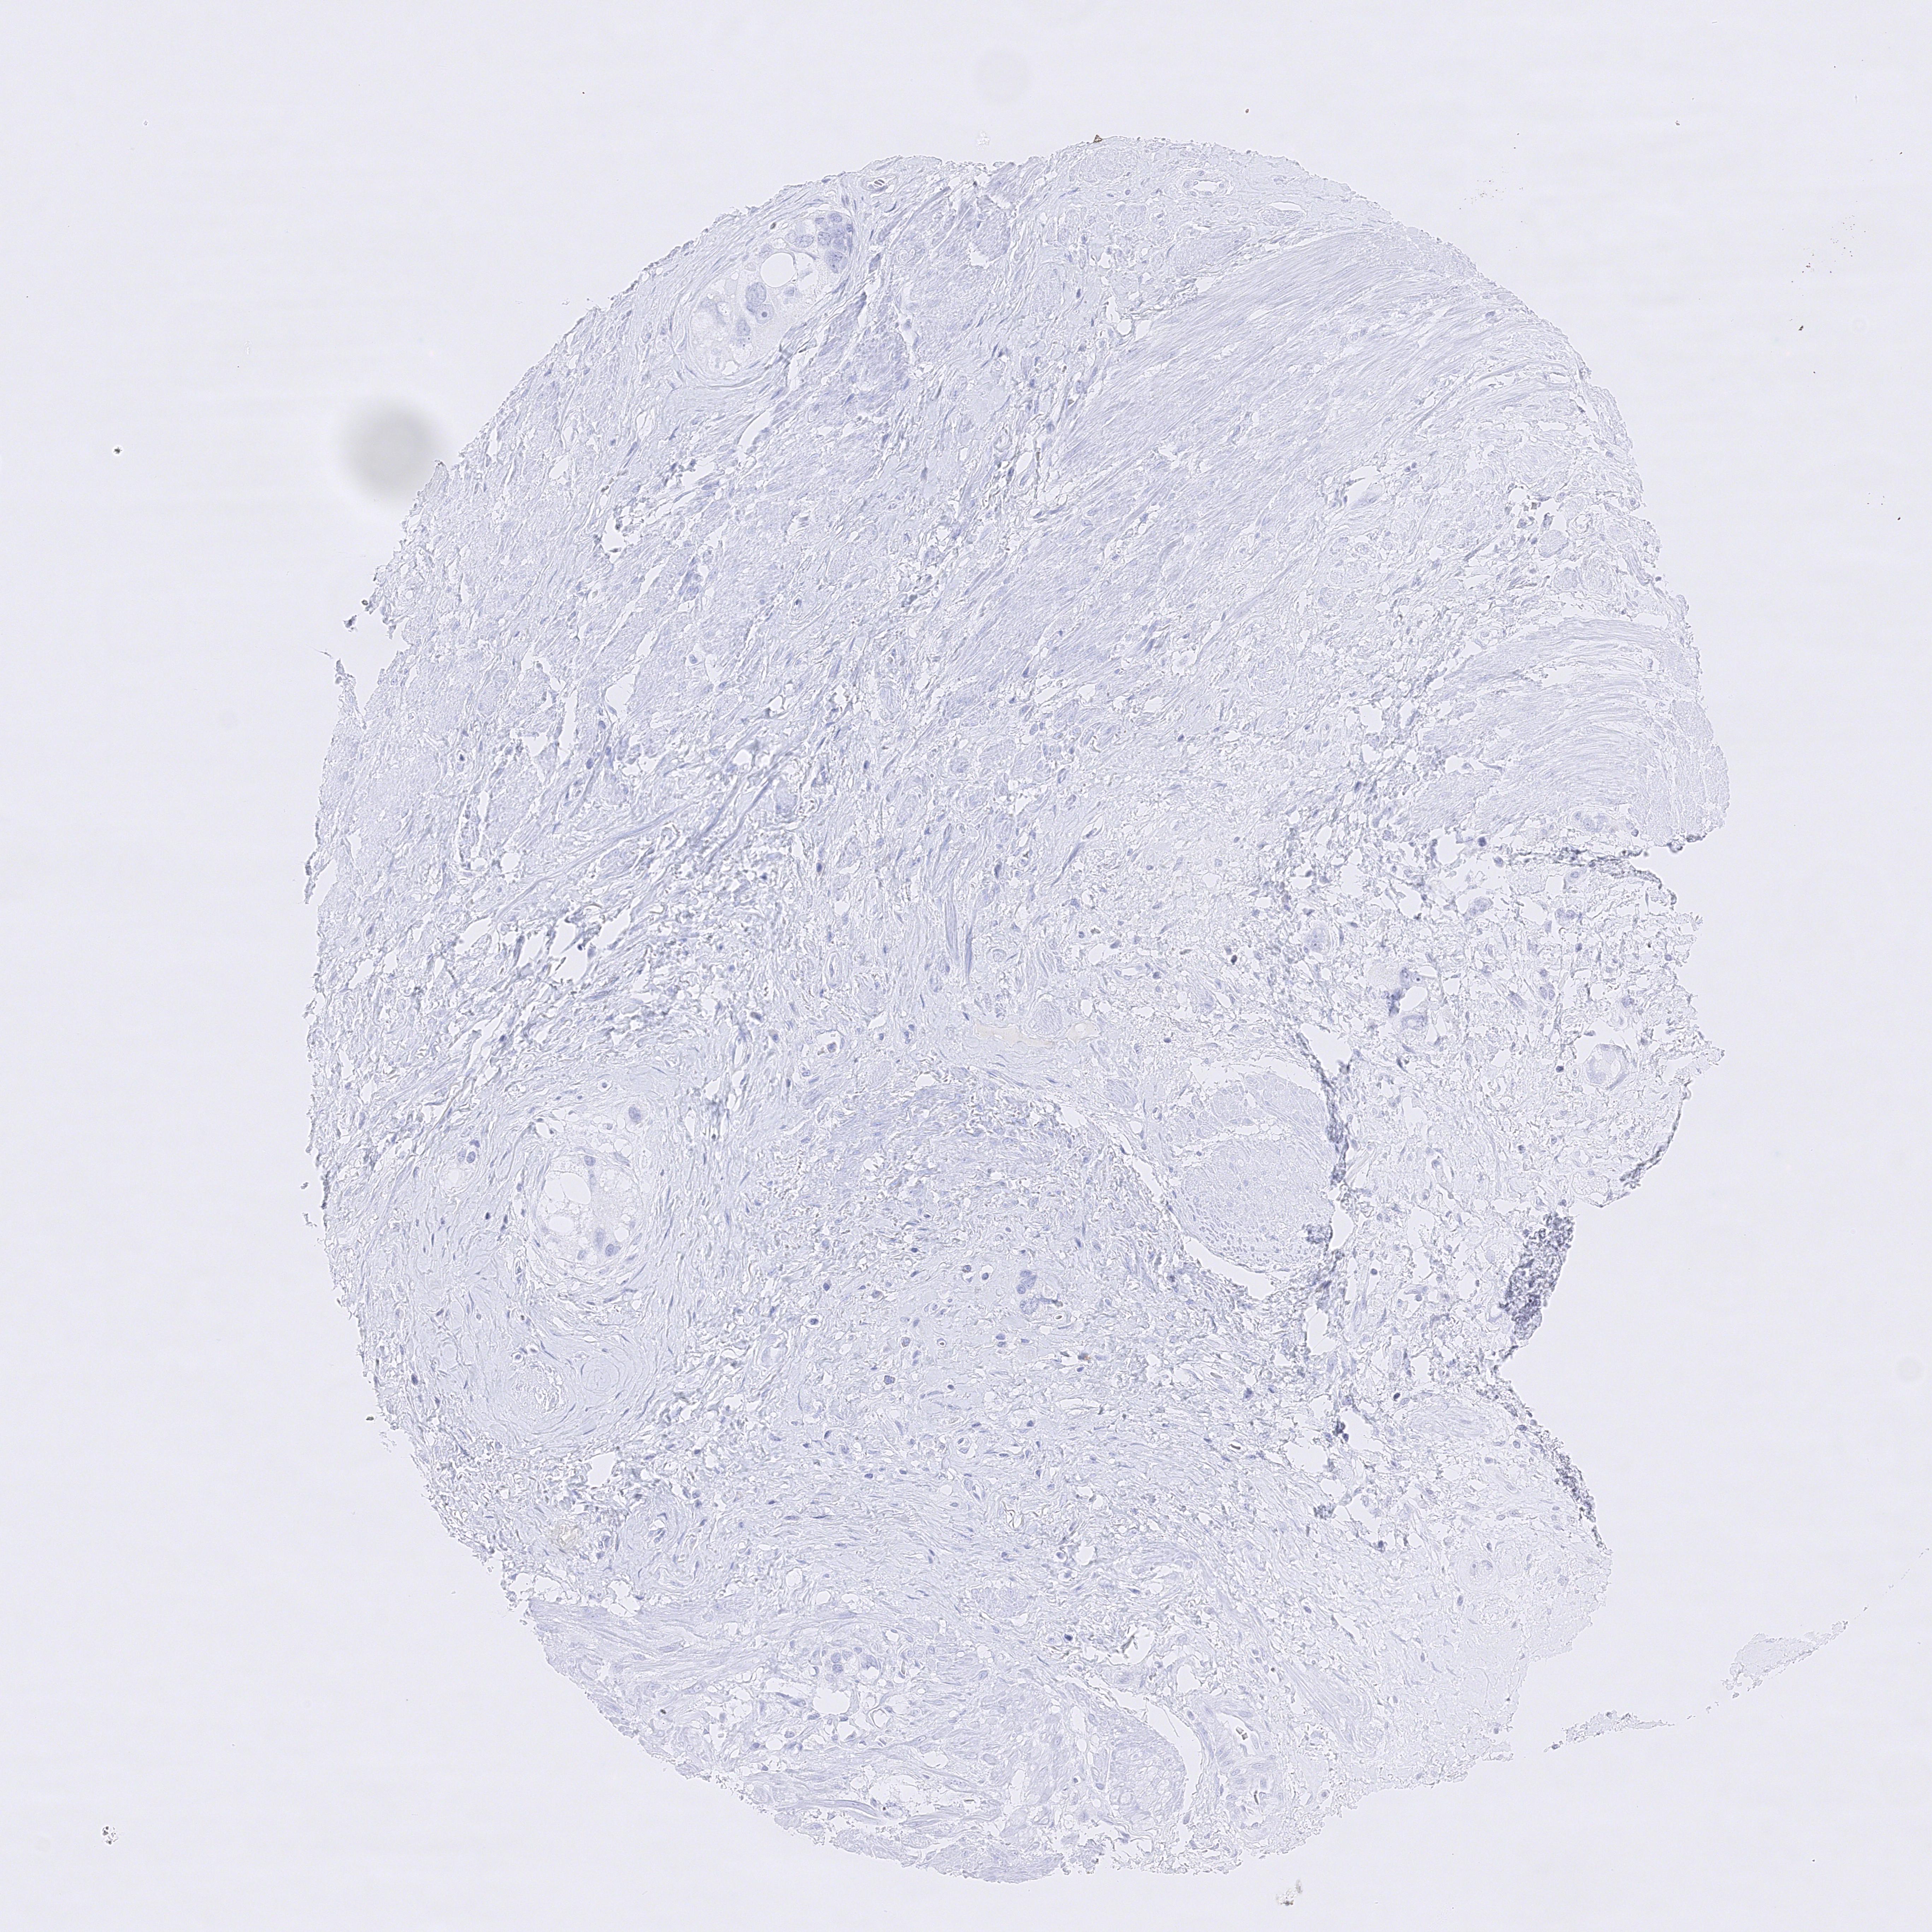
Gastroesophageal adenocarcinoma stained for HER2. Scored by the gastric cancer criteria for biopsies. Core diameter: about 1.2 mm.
HER2 IHC score 0, defined as no group of 5 or more tumor cells with membrane staining. The result is negative.